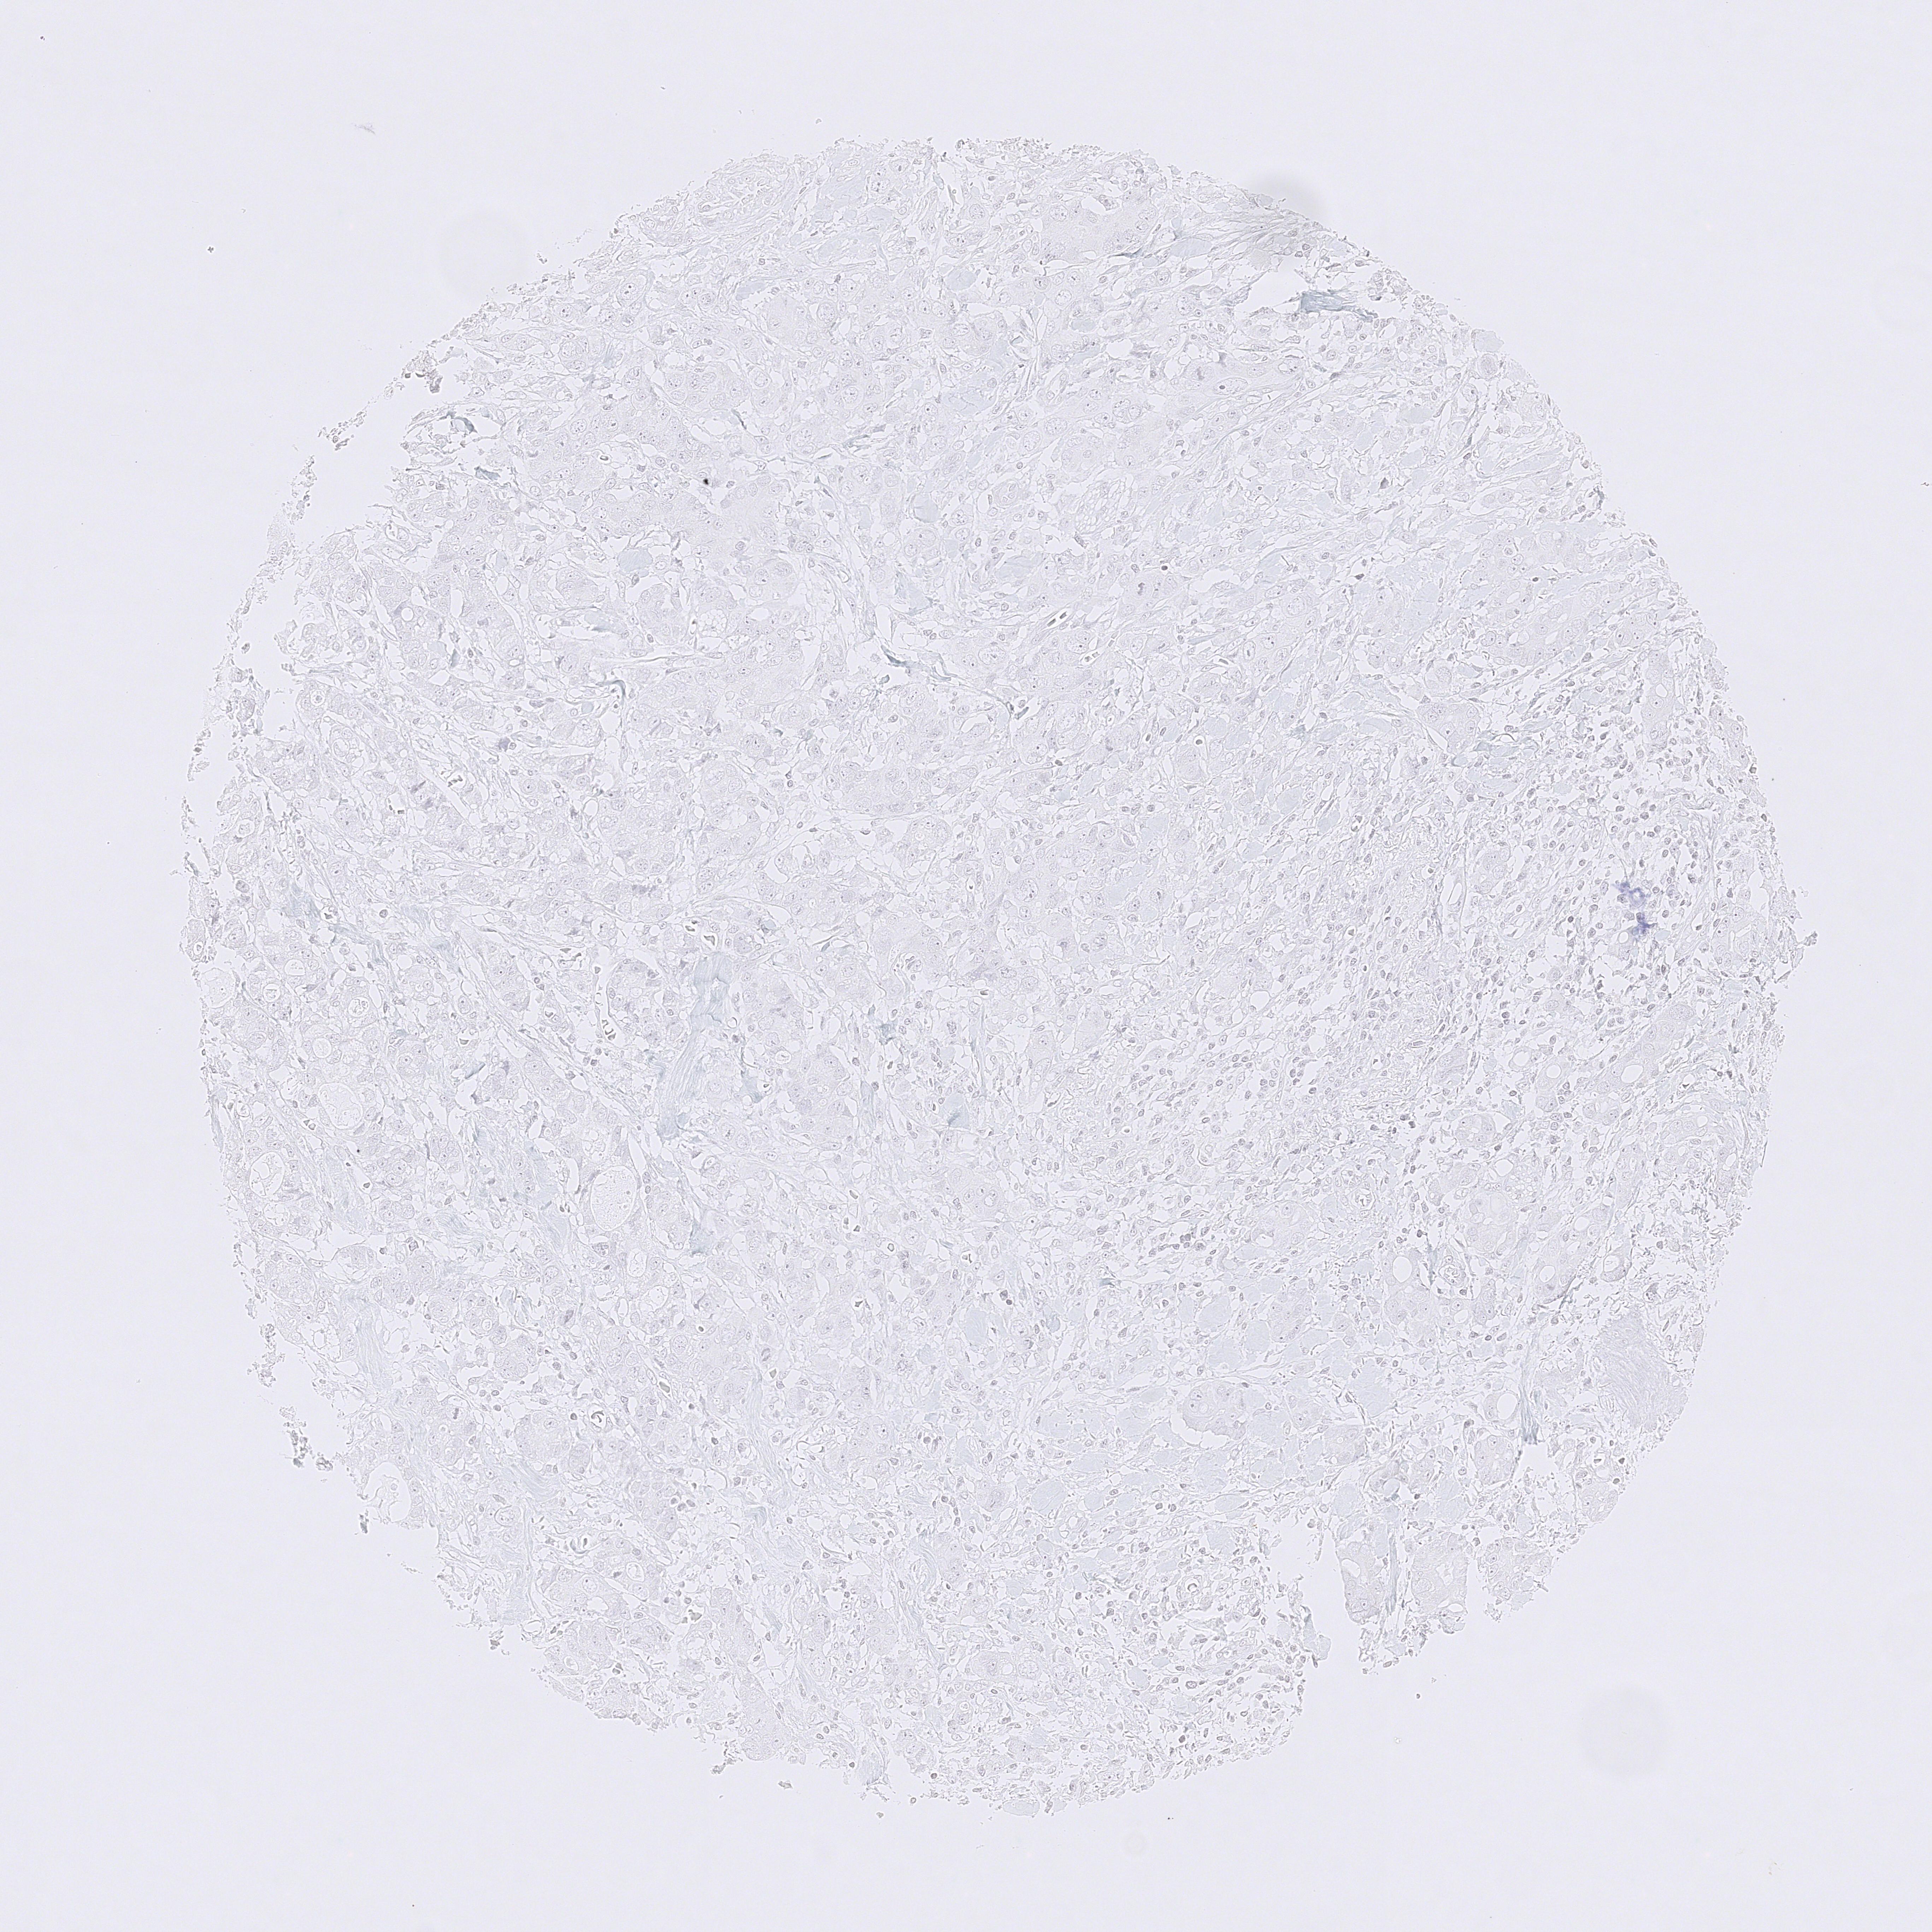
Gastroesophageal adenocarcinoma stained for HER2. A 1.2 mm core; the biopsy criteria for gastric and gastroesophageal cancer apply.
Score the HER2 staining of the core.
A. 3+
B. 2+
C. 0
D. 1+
C. 0